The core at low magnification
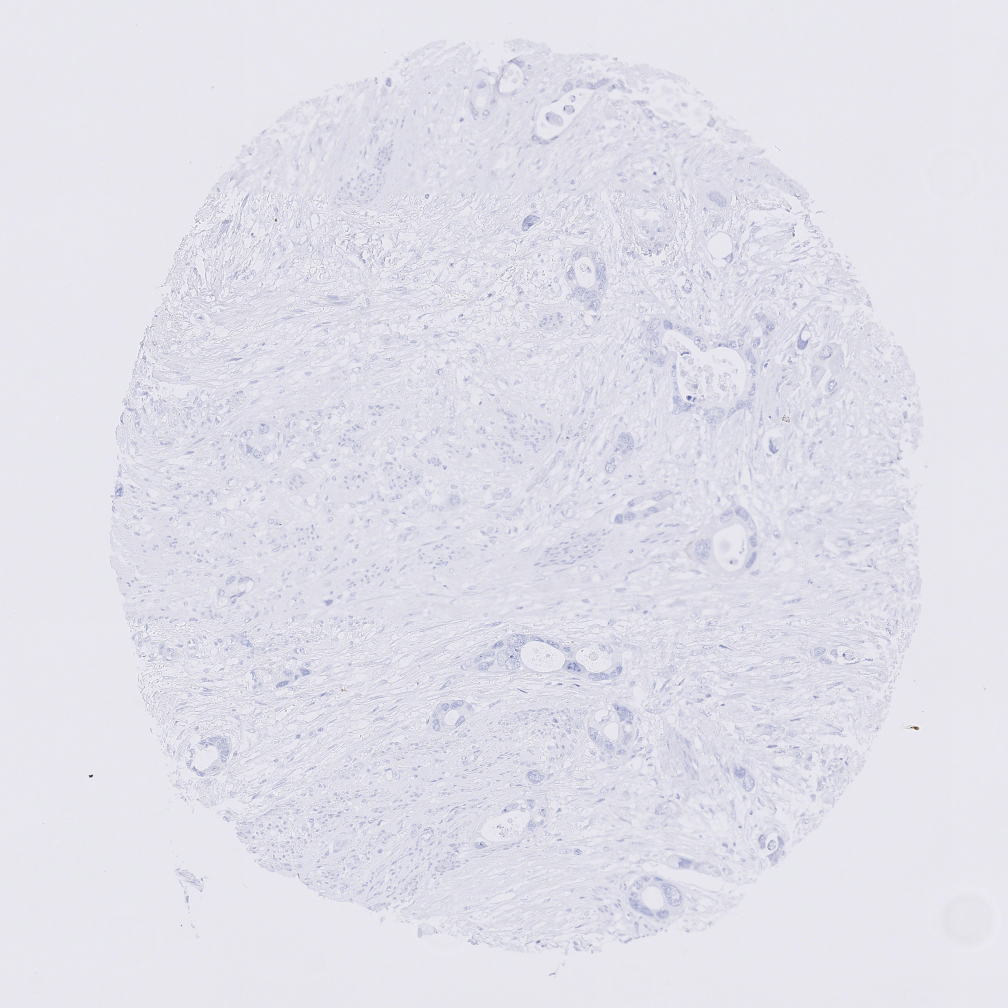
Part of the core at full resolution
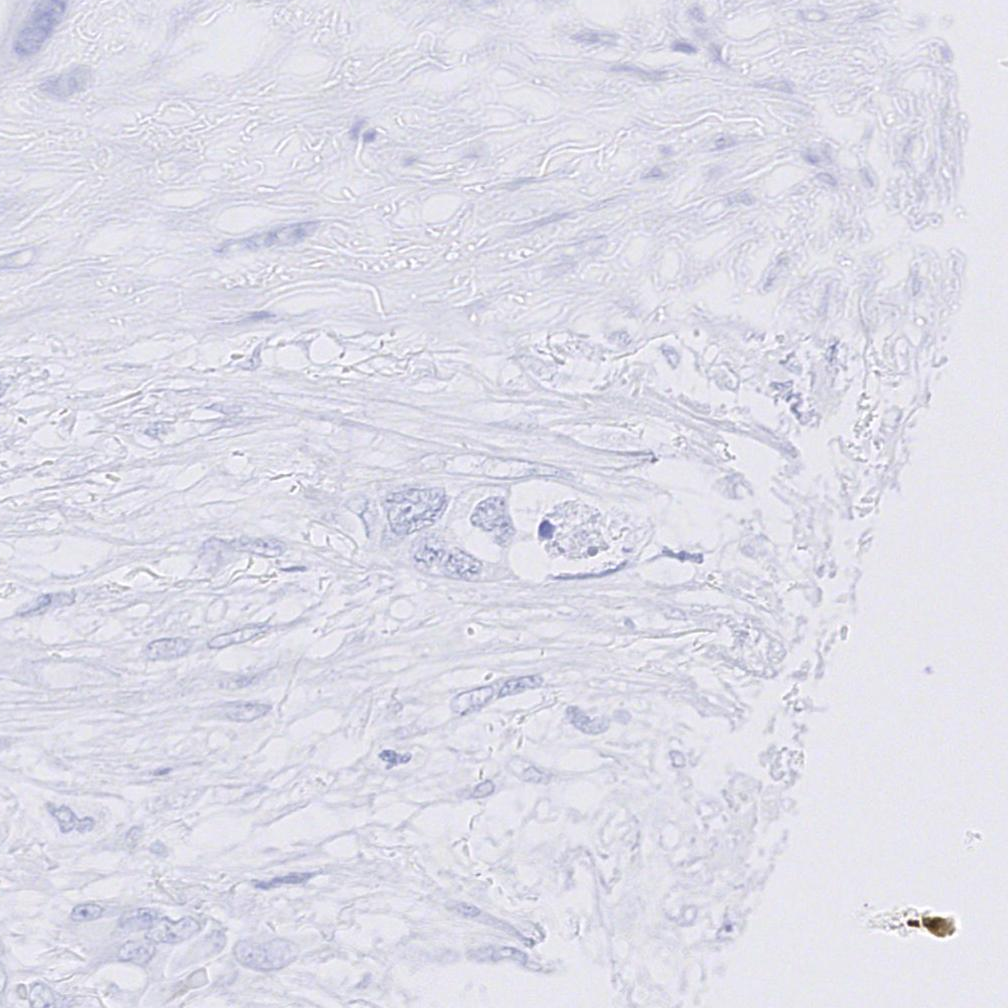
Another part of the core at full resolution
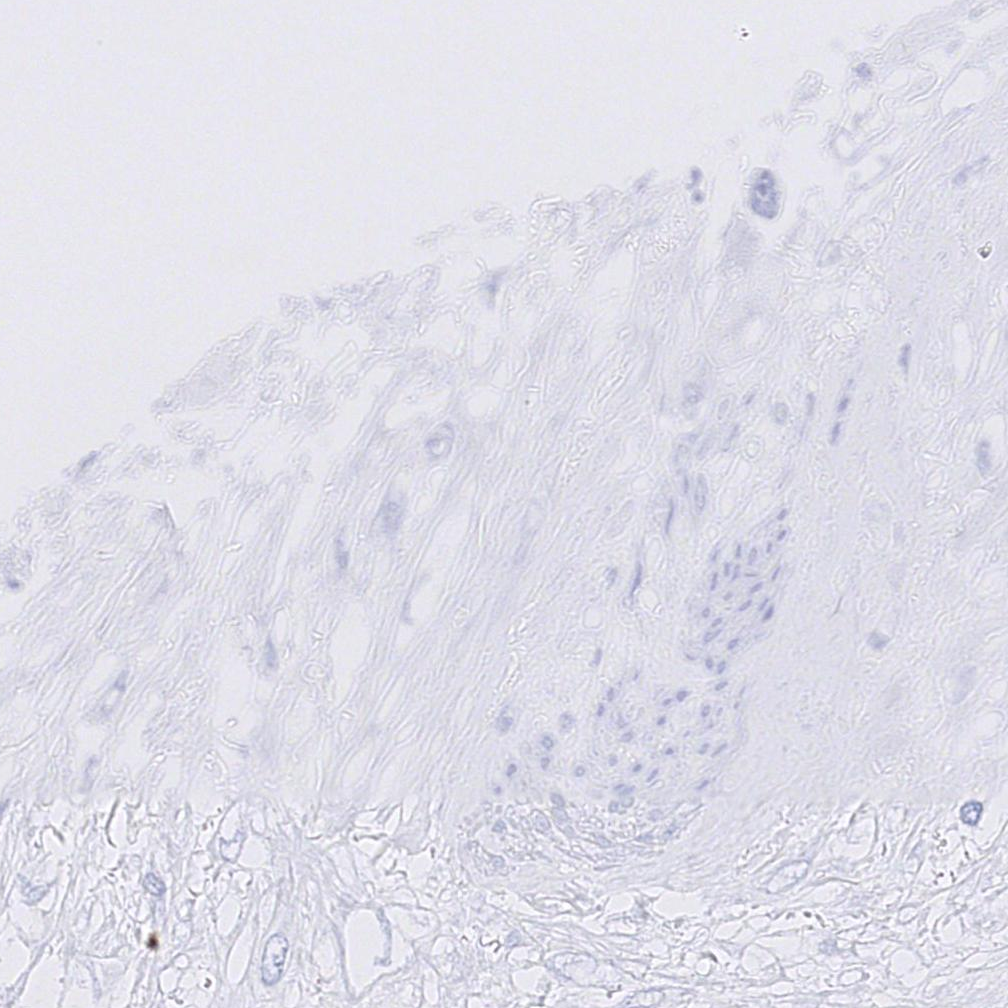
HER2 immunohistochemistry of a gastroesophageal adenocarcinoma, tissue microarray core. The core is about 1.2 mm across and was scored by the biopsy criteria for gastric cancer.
{"her2_score": "0", "interpretation": "negative"}